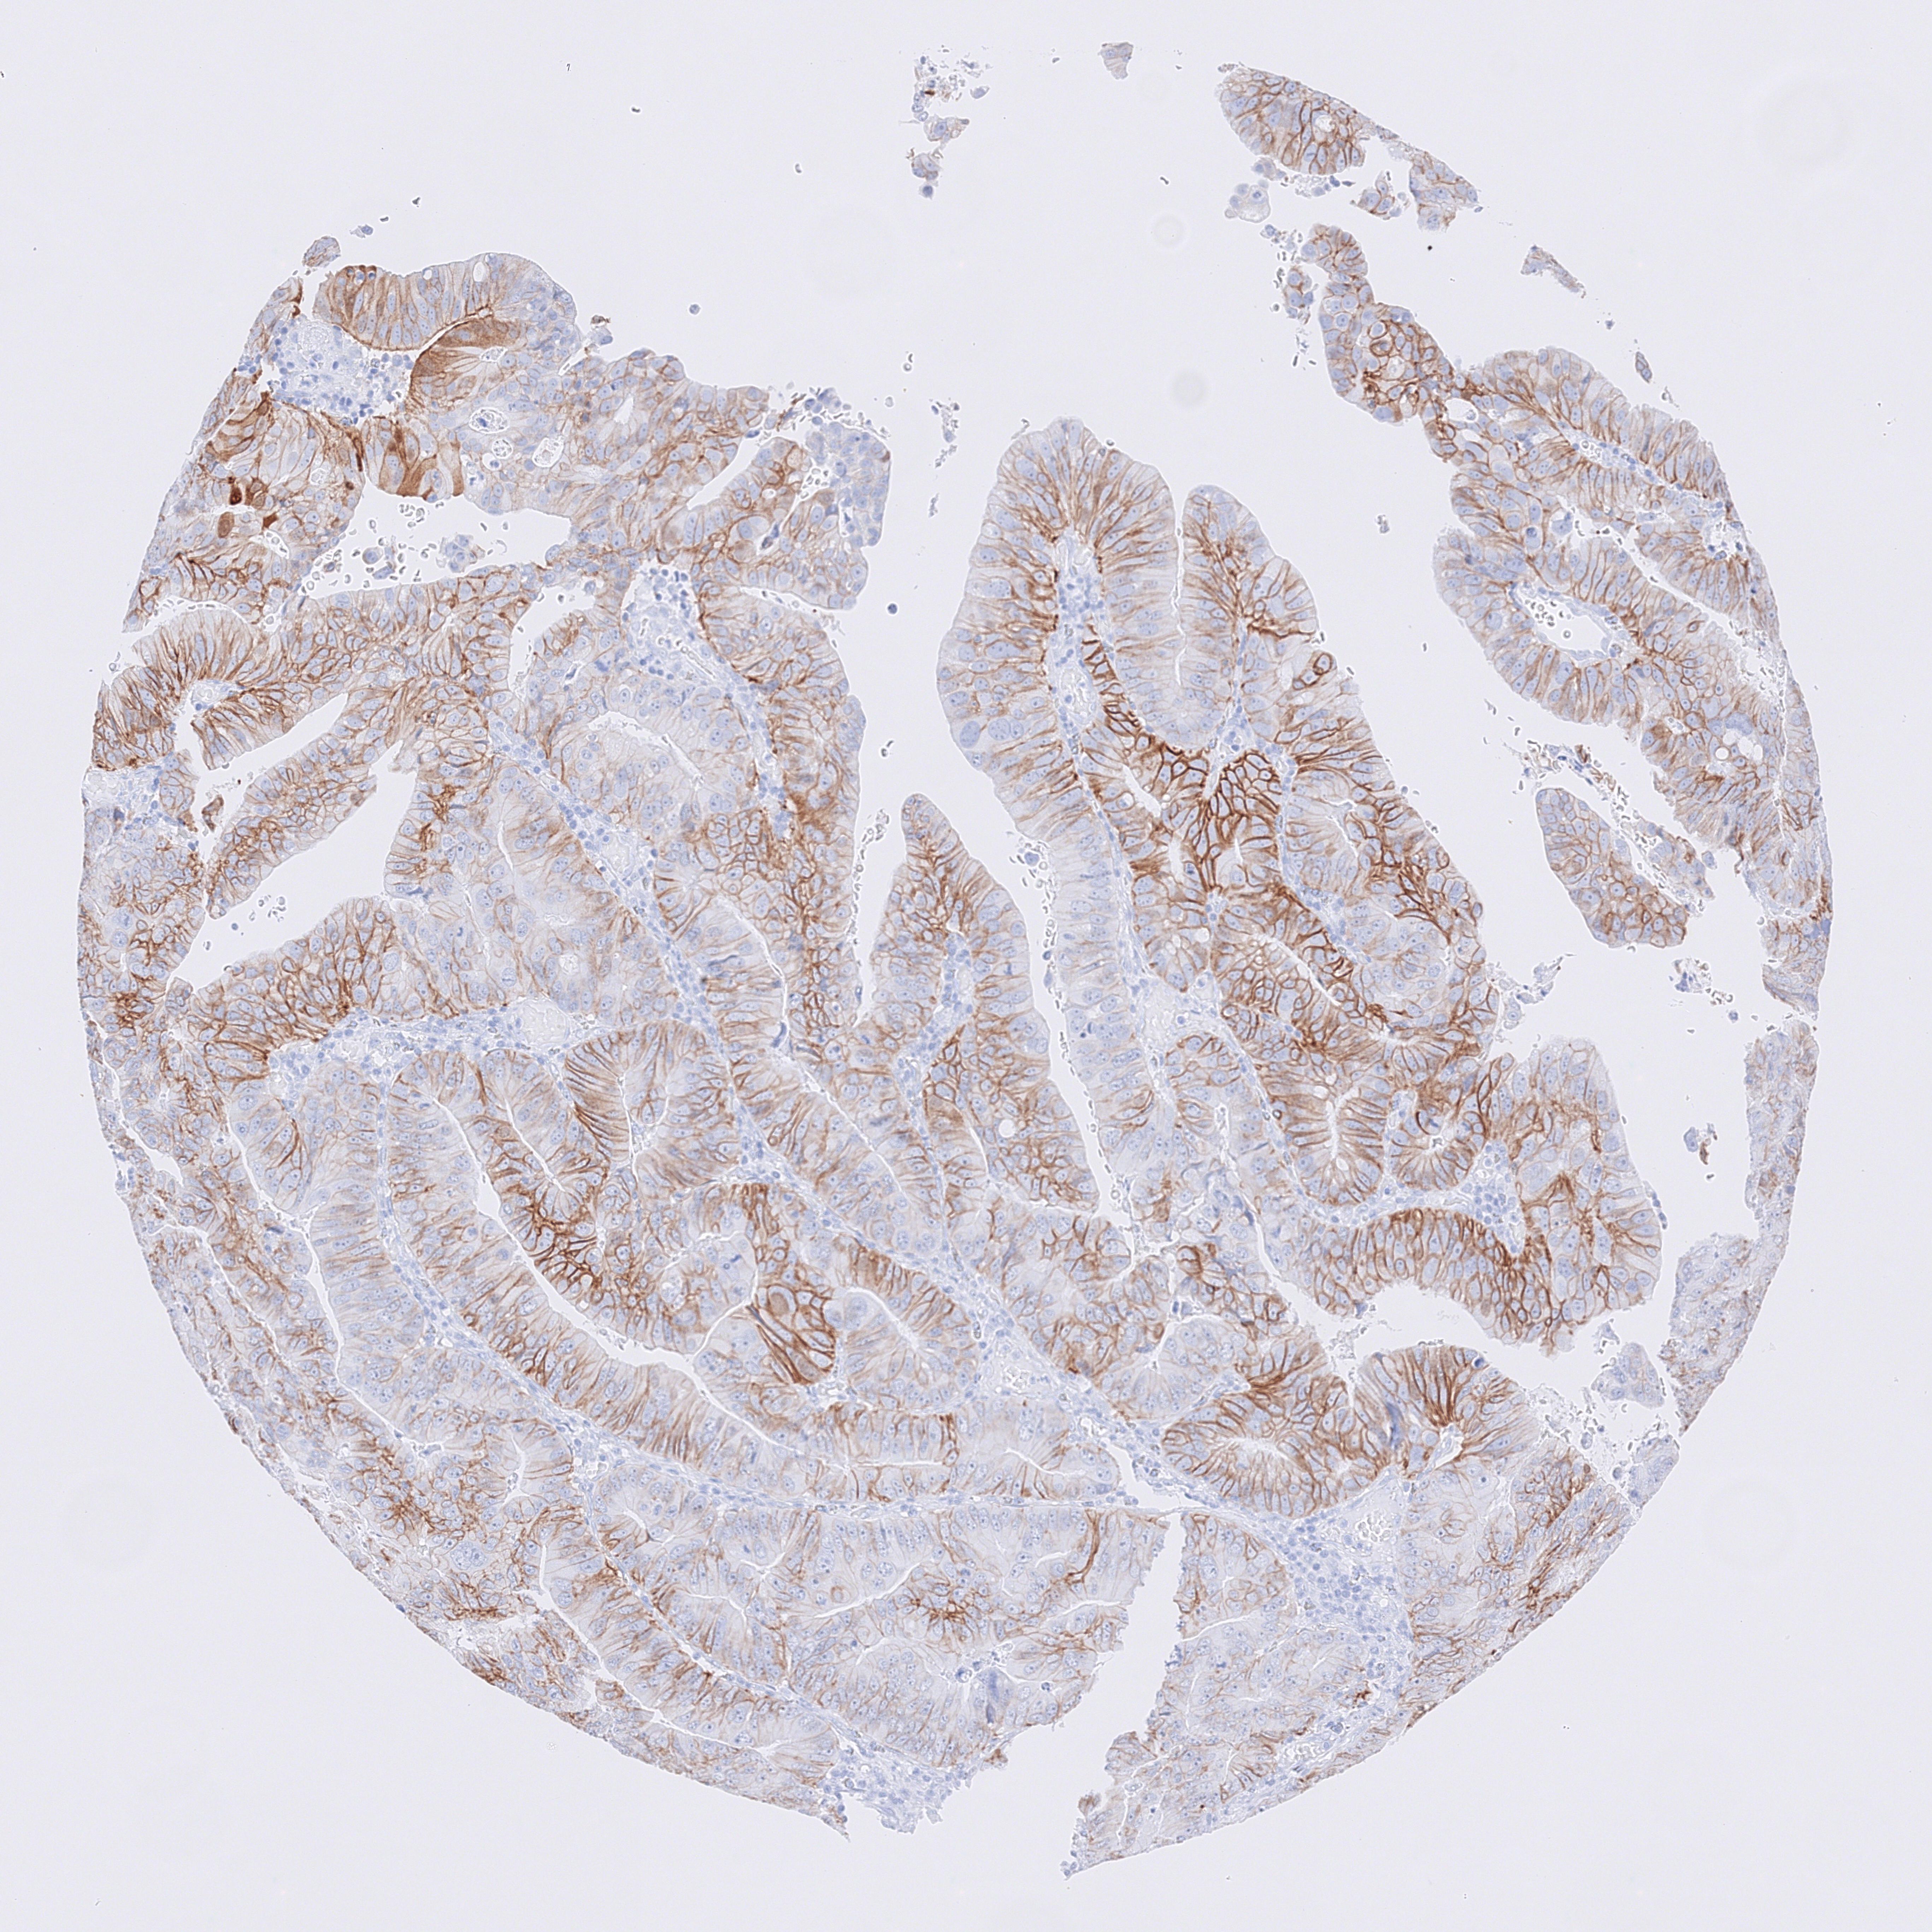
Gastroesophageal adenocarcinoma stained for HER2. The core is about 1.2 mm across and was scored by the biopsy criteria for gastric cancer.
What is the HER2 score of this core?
IHC score 3+, positive.